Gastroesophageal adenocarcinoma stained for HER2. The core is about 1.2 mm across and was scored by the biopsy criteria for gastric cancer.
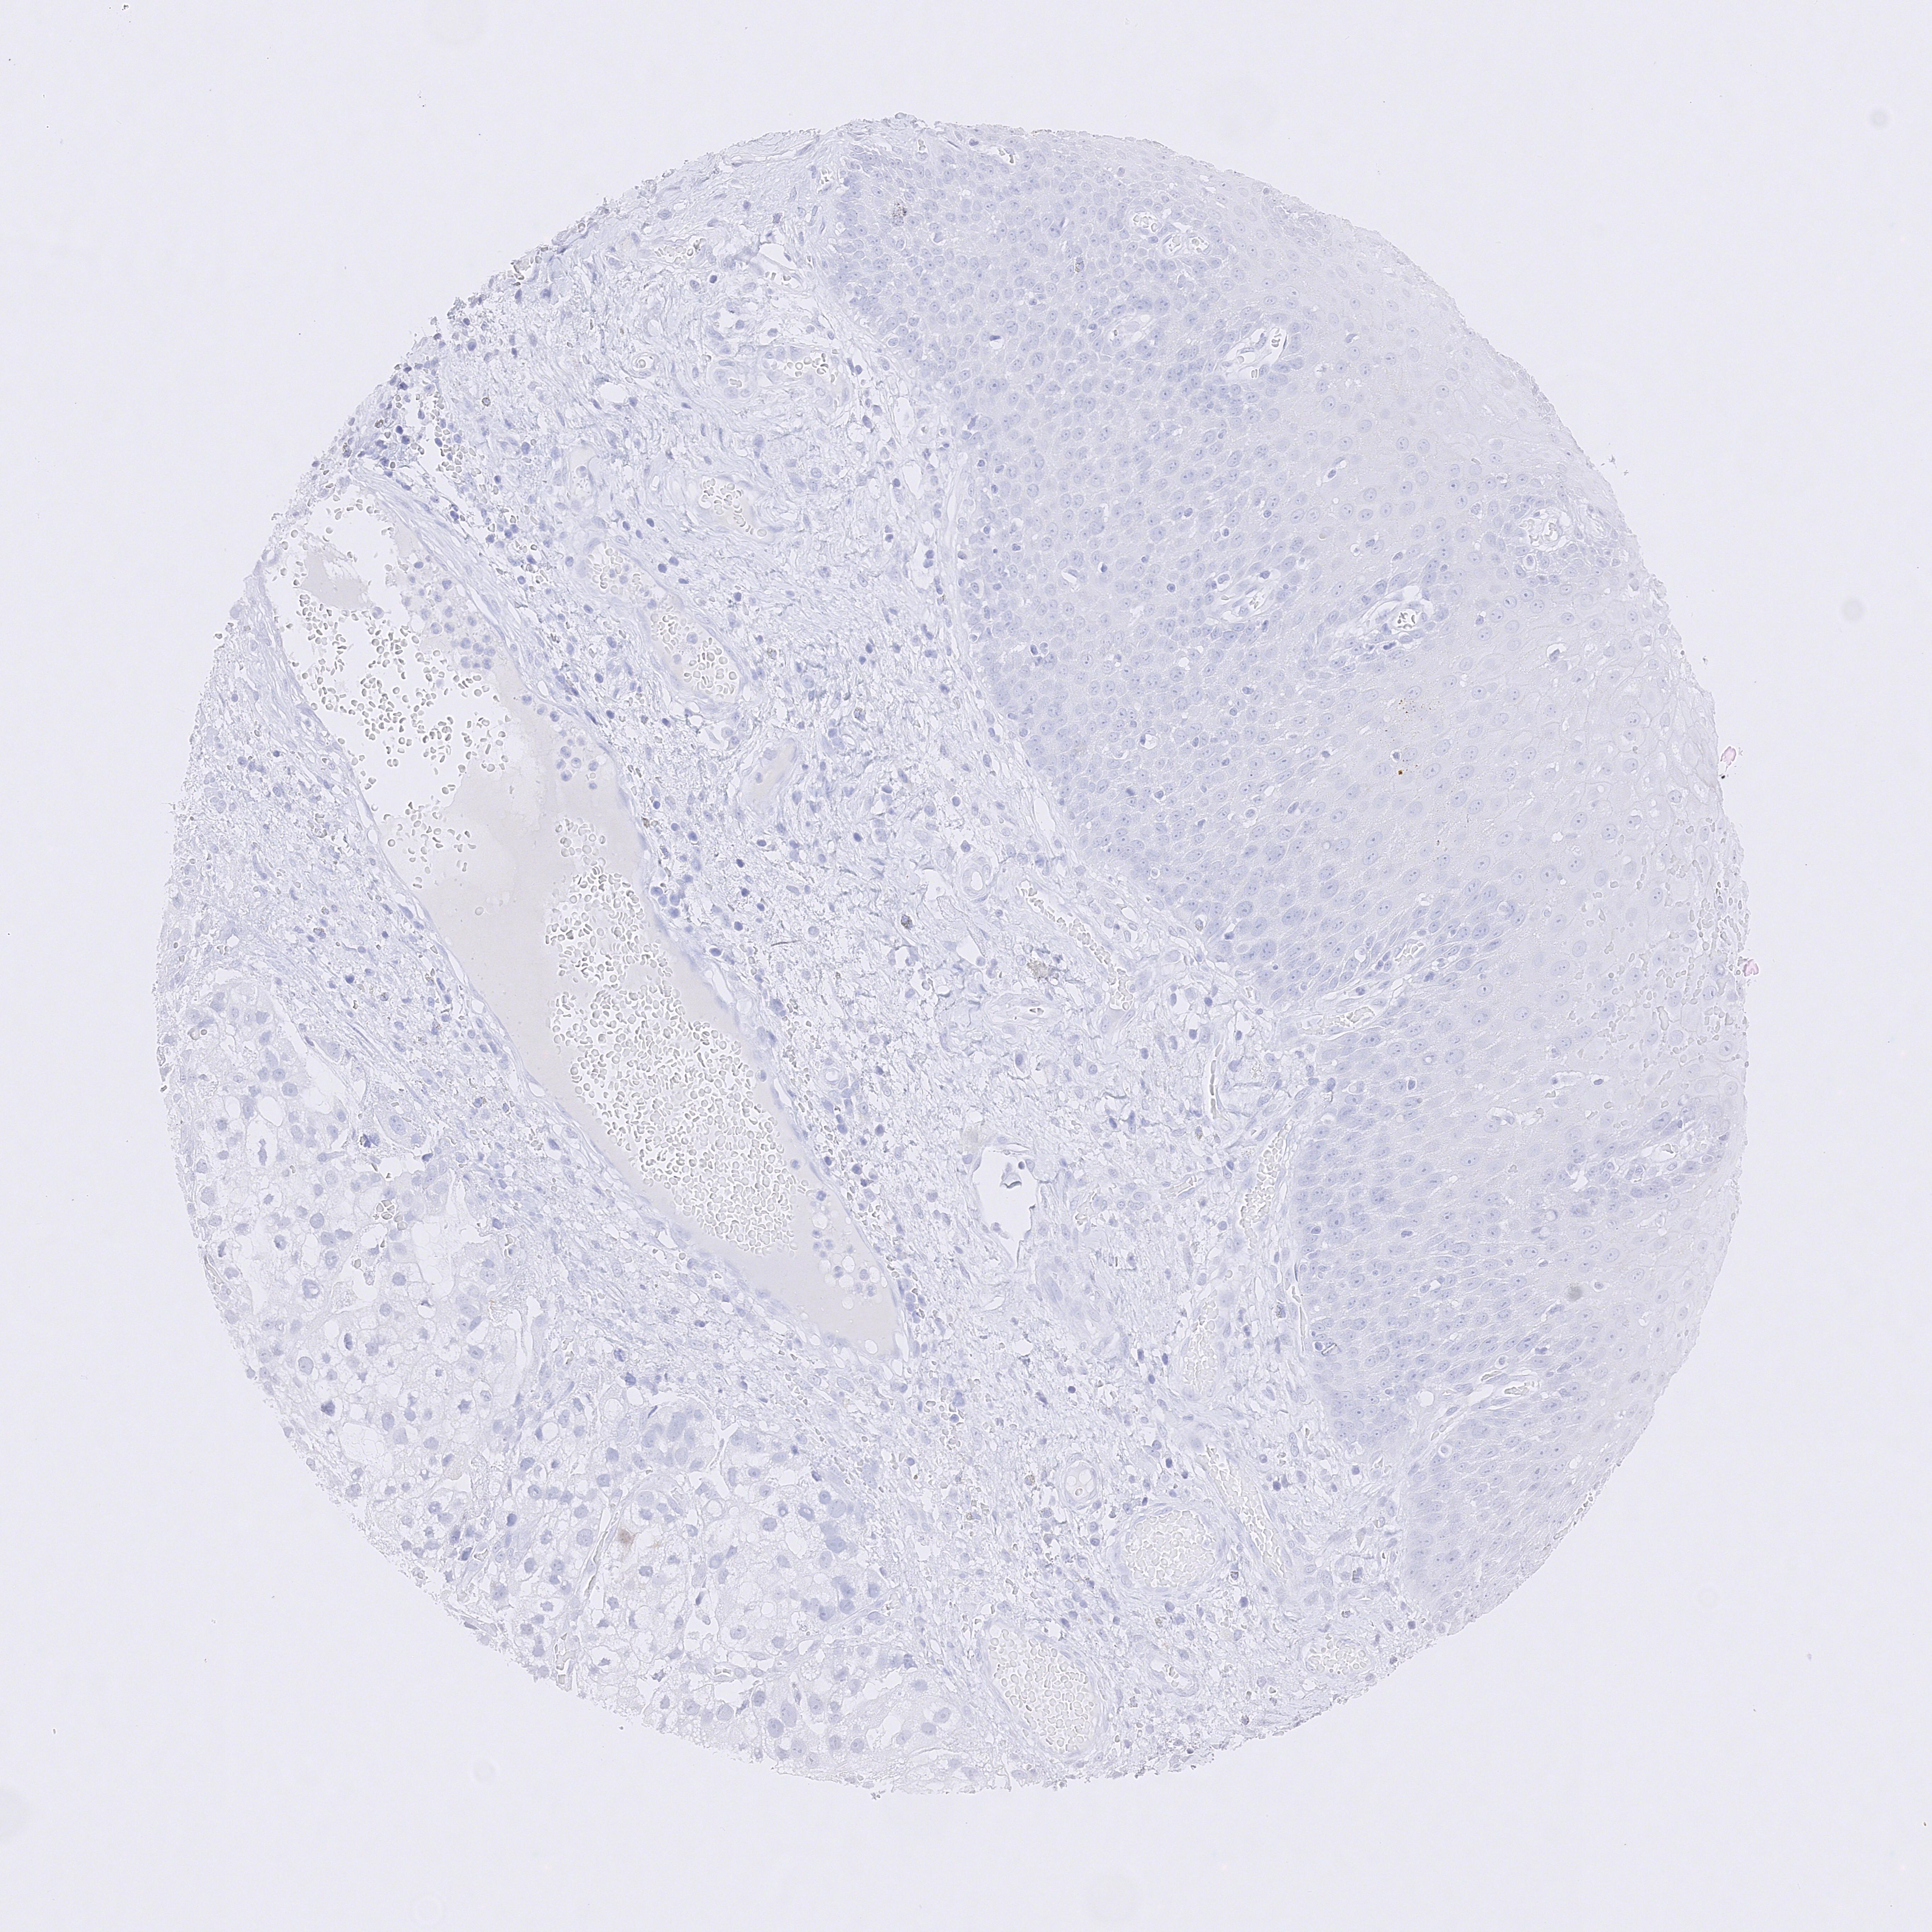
HER2 score: 0
Interpretation: negative